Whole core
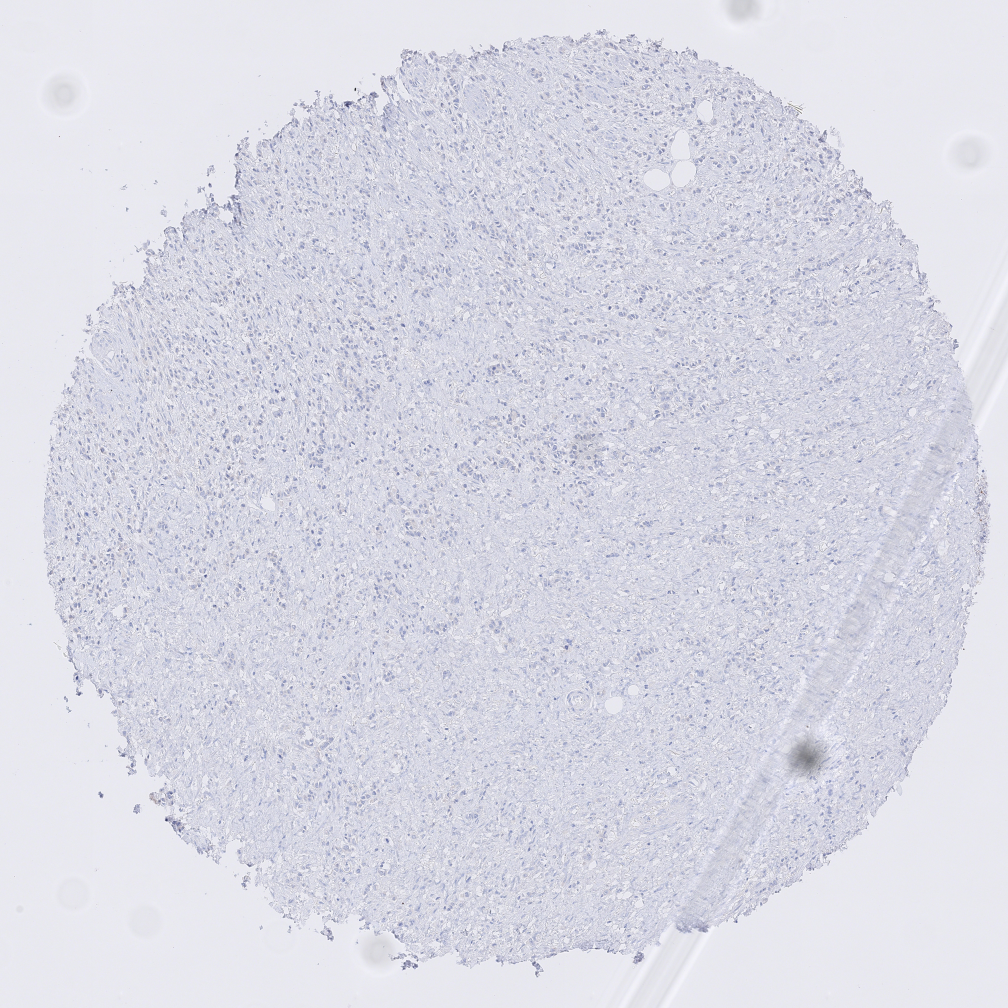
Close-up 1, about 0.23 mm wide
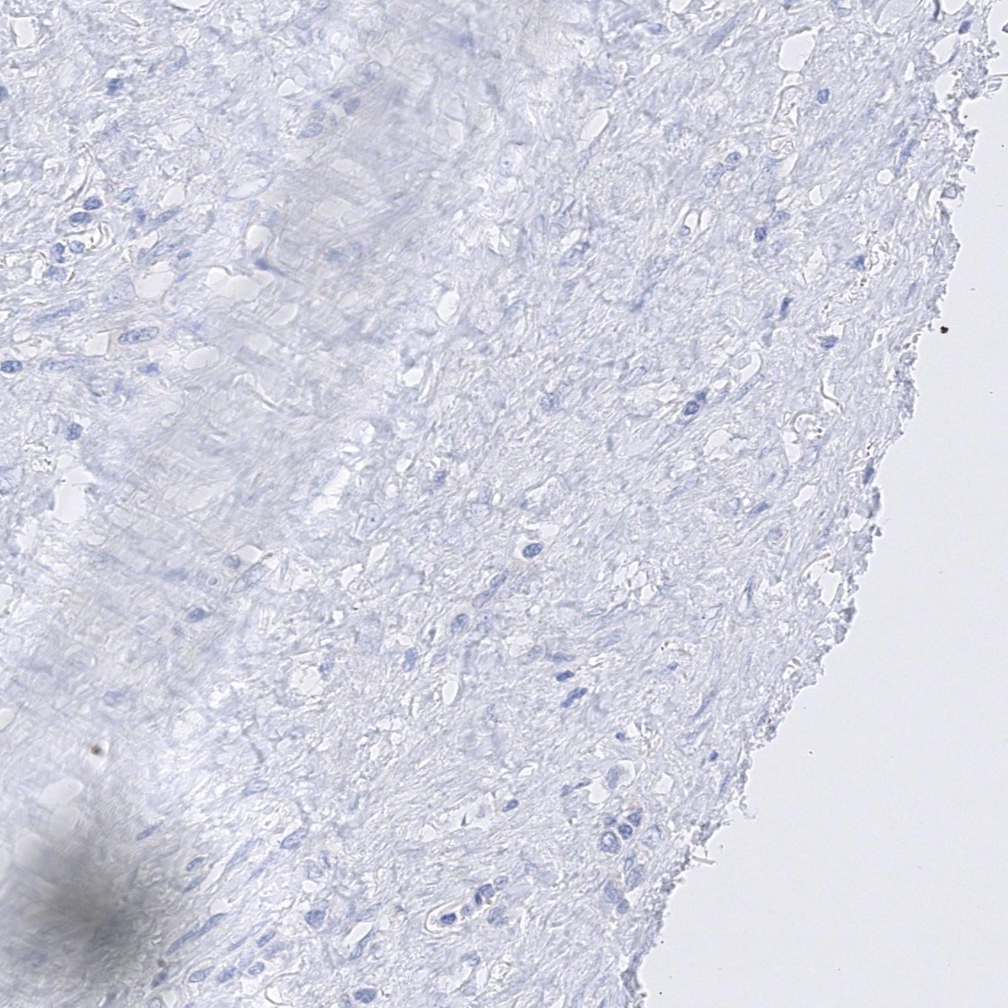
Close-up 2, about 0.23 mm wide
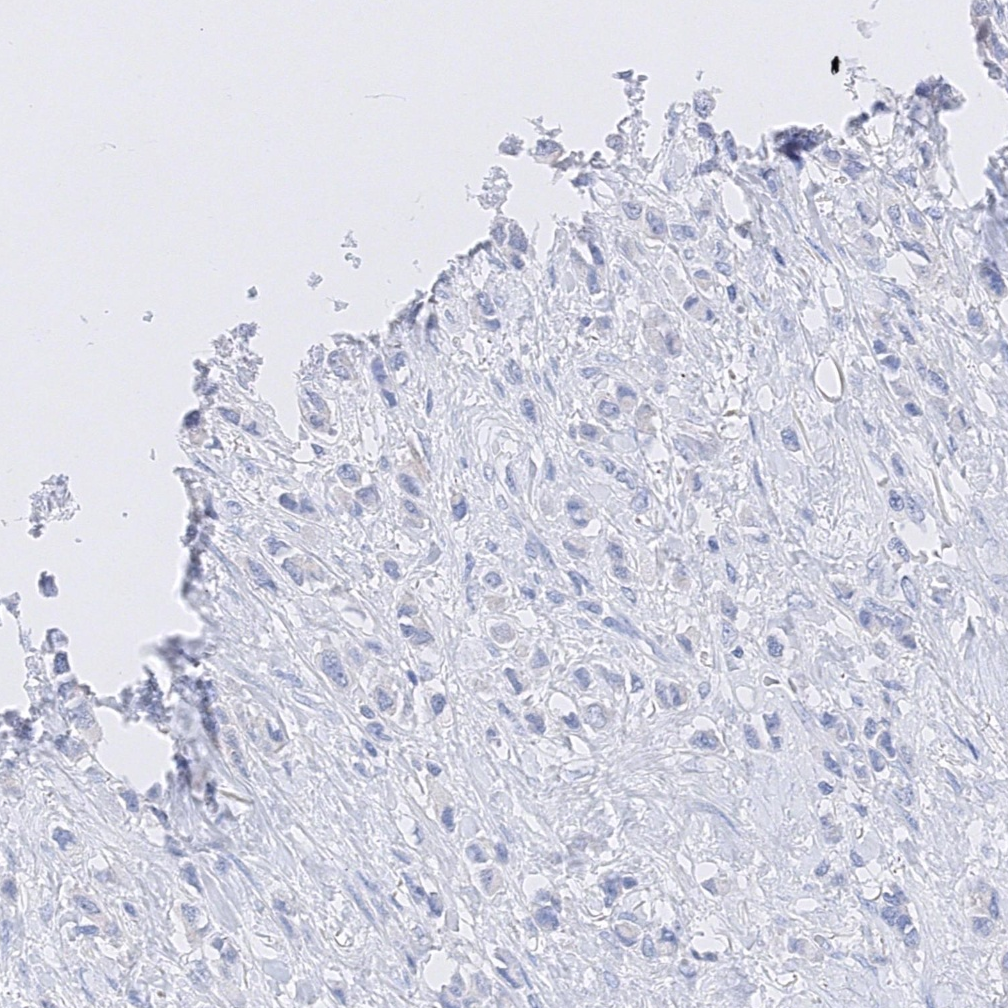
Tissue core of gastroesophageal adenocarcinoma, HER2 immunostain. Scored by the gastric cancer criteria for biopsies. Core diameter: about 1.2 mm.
HER2 status: negative